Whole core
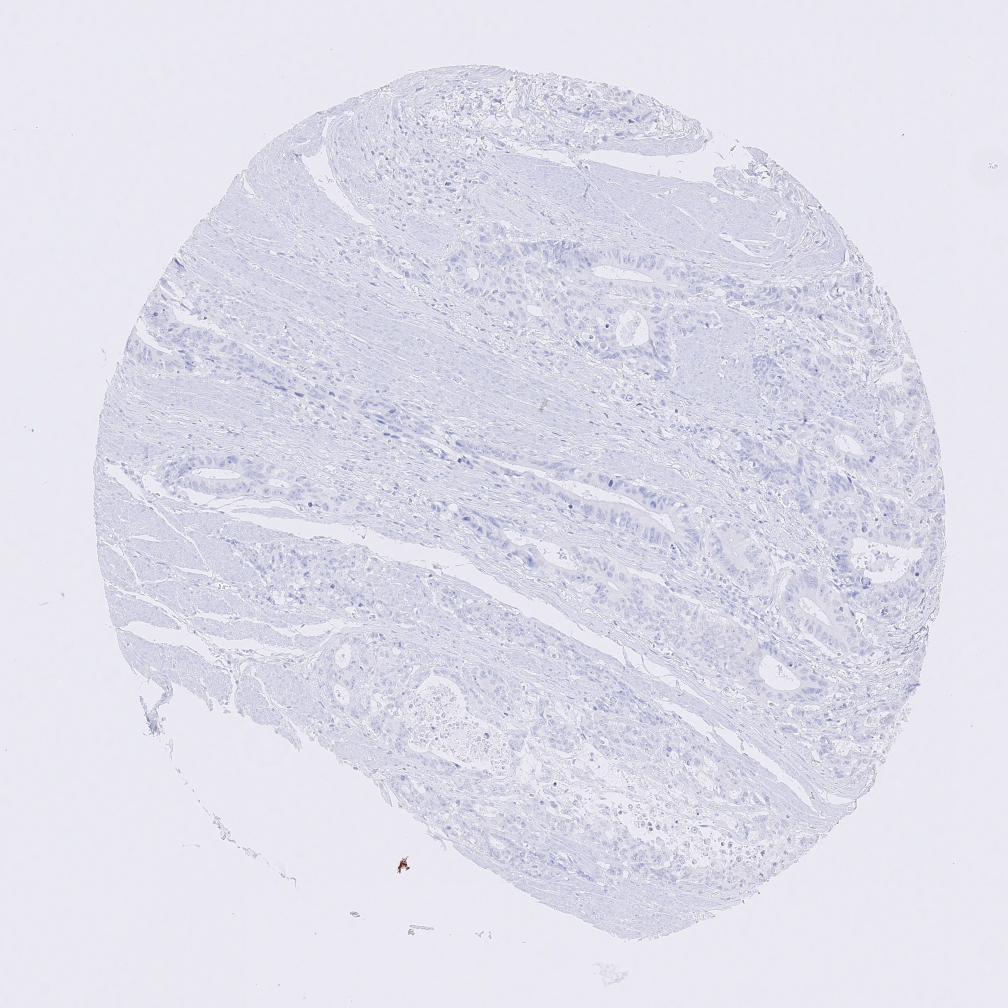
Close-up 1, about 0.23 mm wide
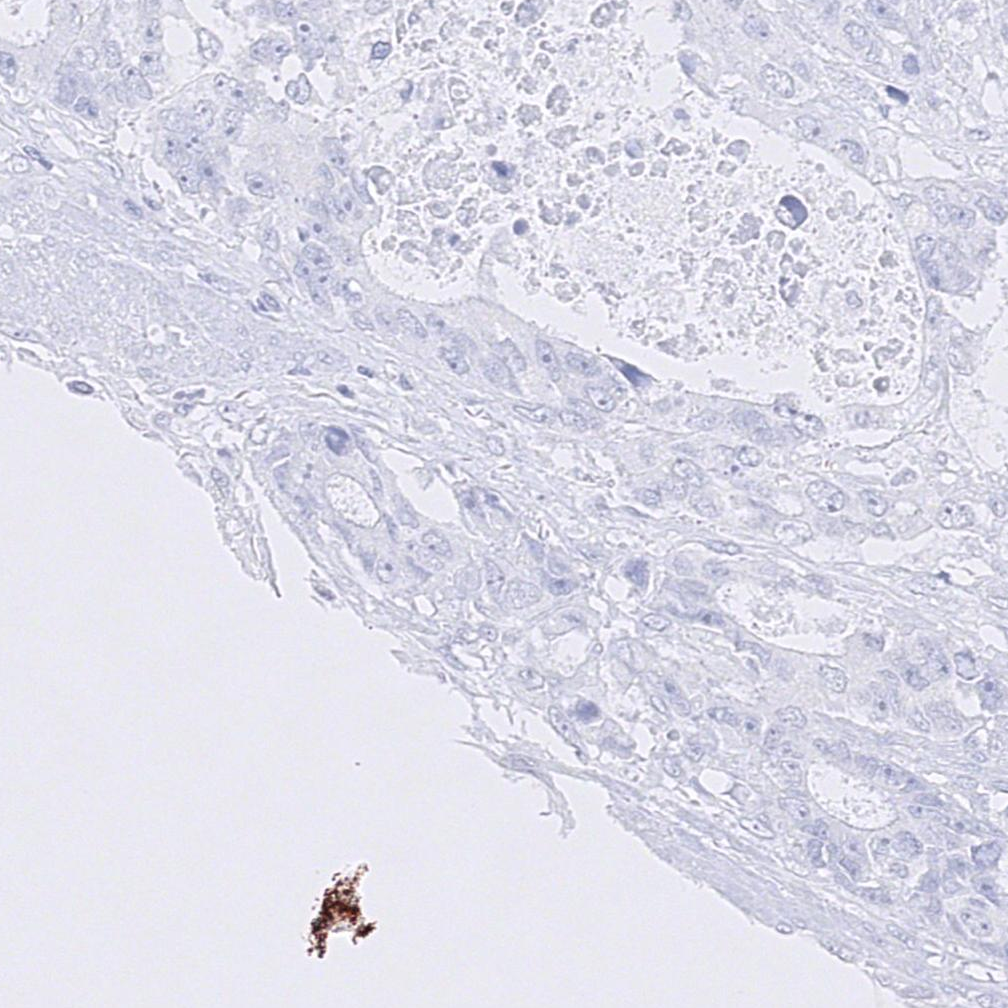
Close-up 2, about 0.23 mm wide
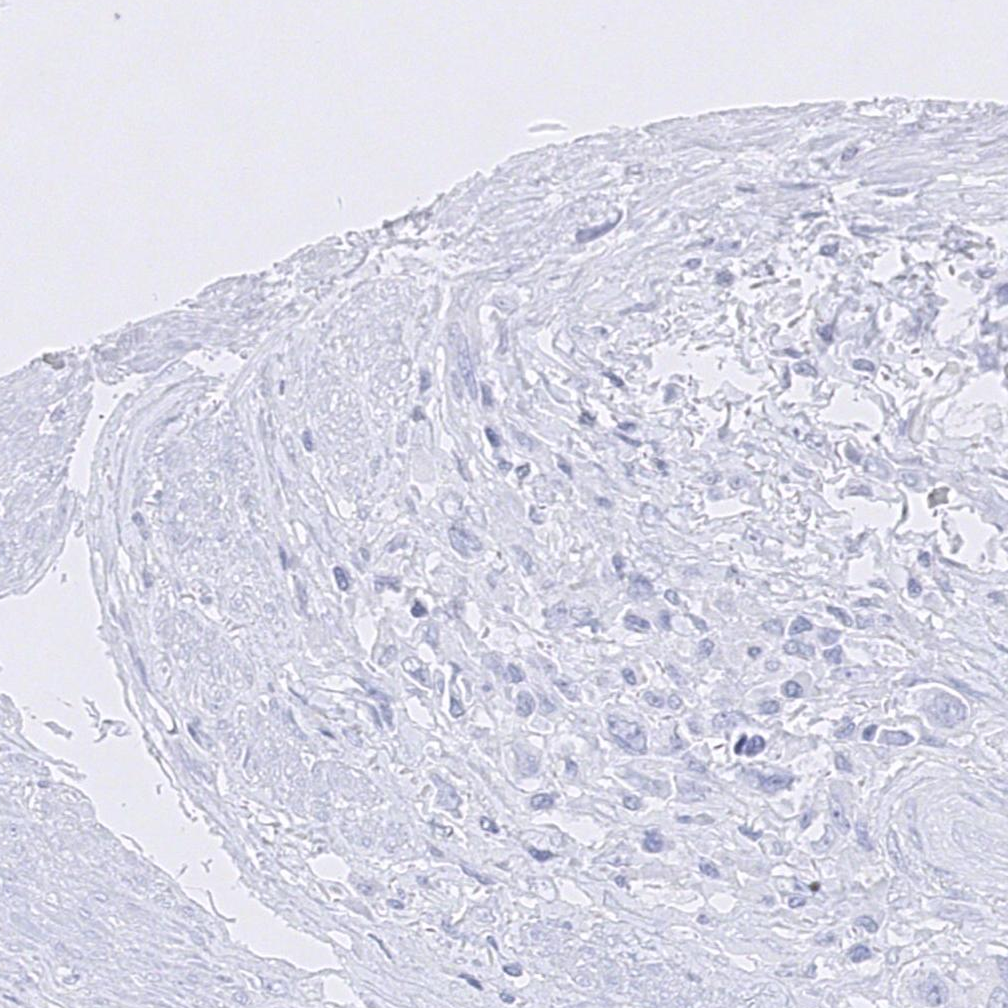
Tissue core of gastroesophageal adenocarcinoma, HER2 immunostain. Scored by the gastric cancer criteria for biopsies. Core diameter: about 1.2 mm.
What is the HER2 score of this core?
Score 0, which is negative.